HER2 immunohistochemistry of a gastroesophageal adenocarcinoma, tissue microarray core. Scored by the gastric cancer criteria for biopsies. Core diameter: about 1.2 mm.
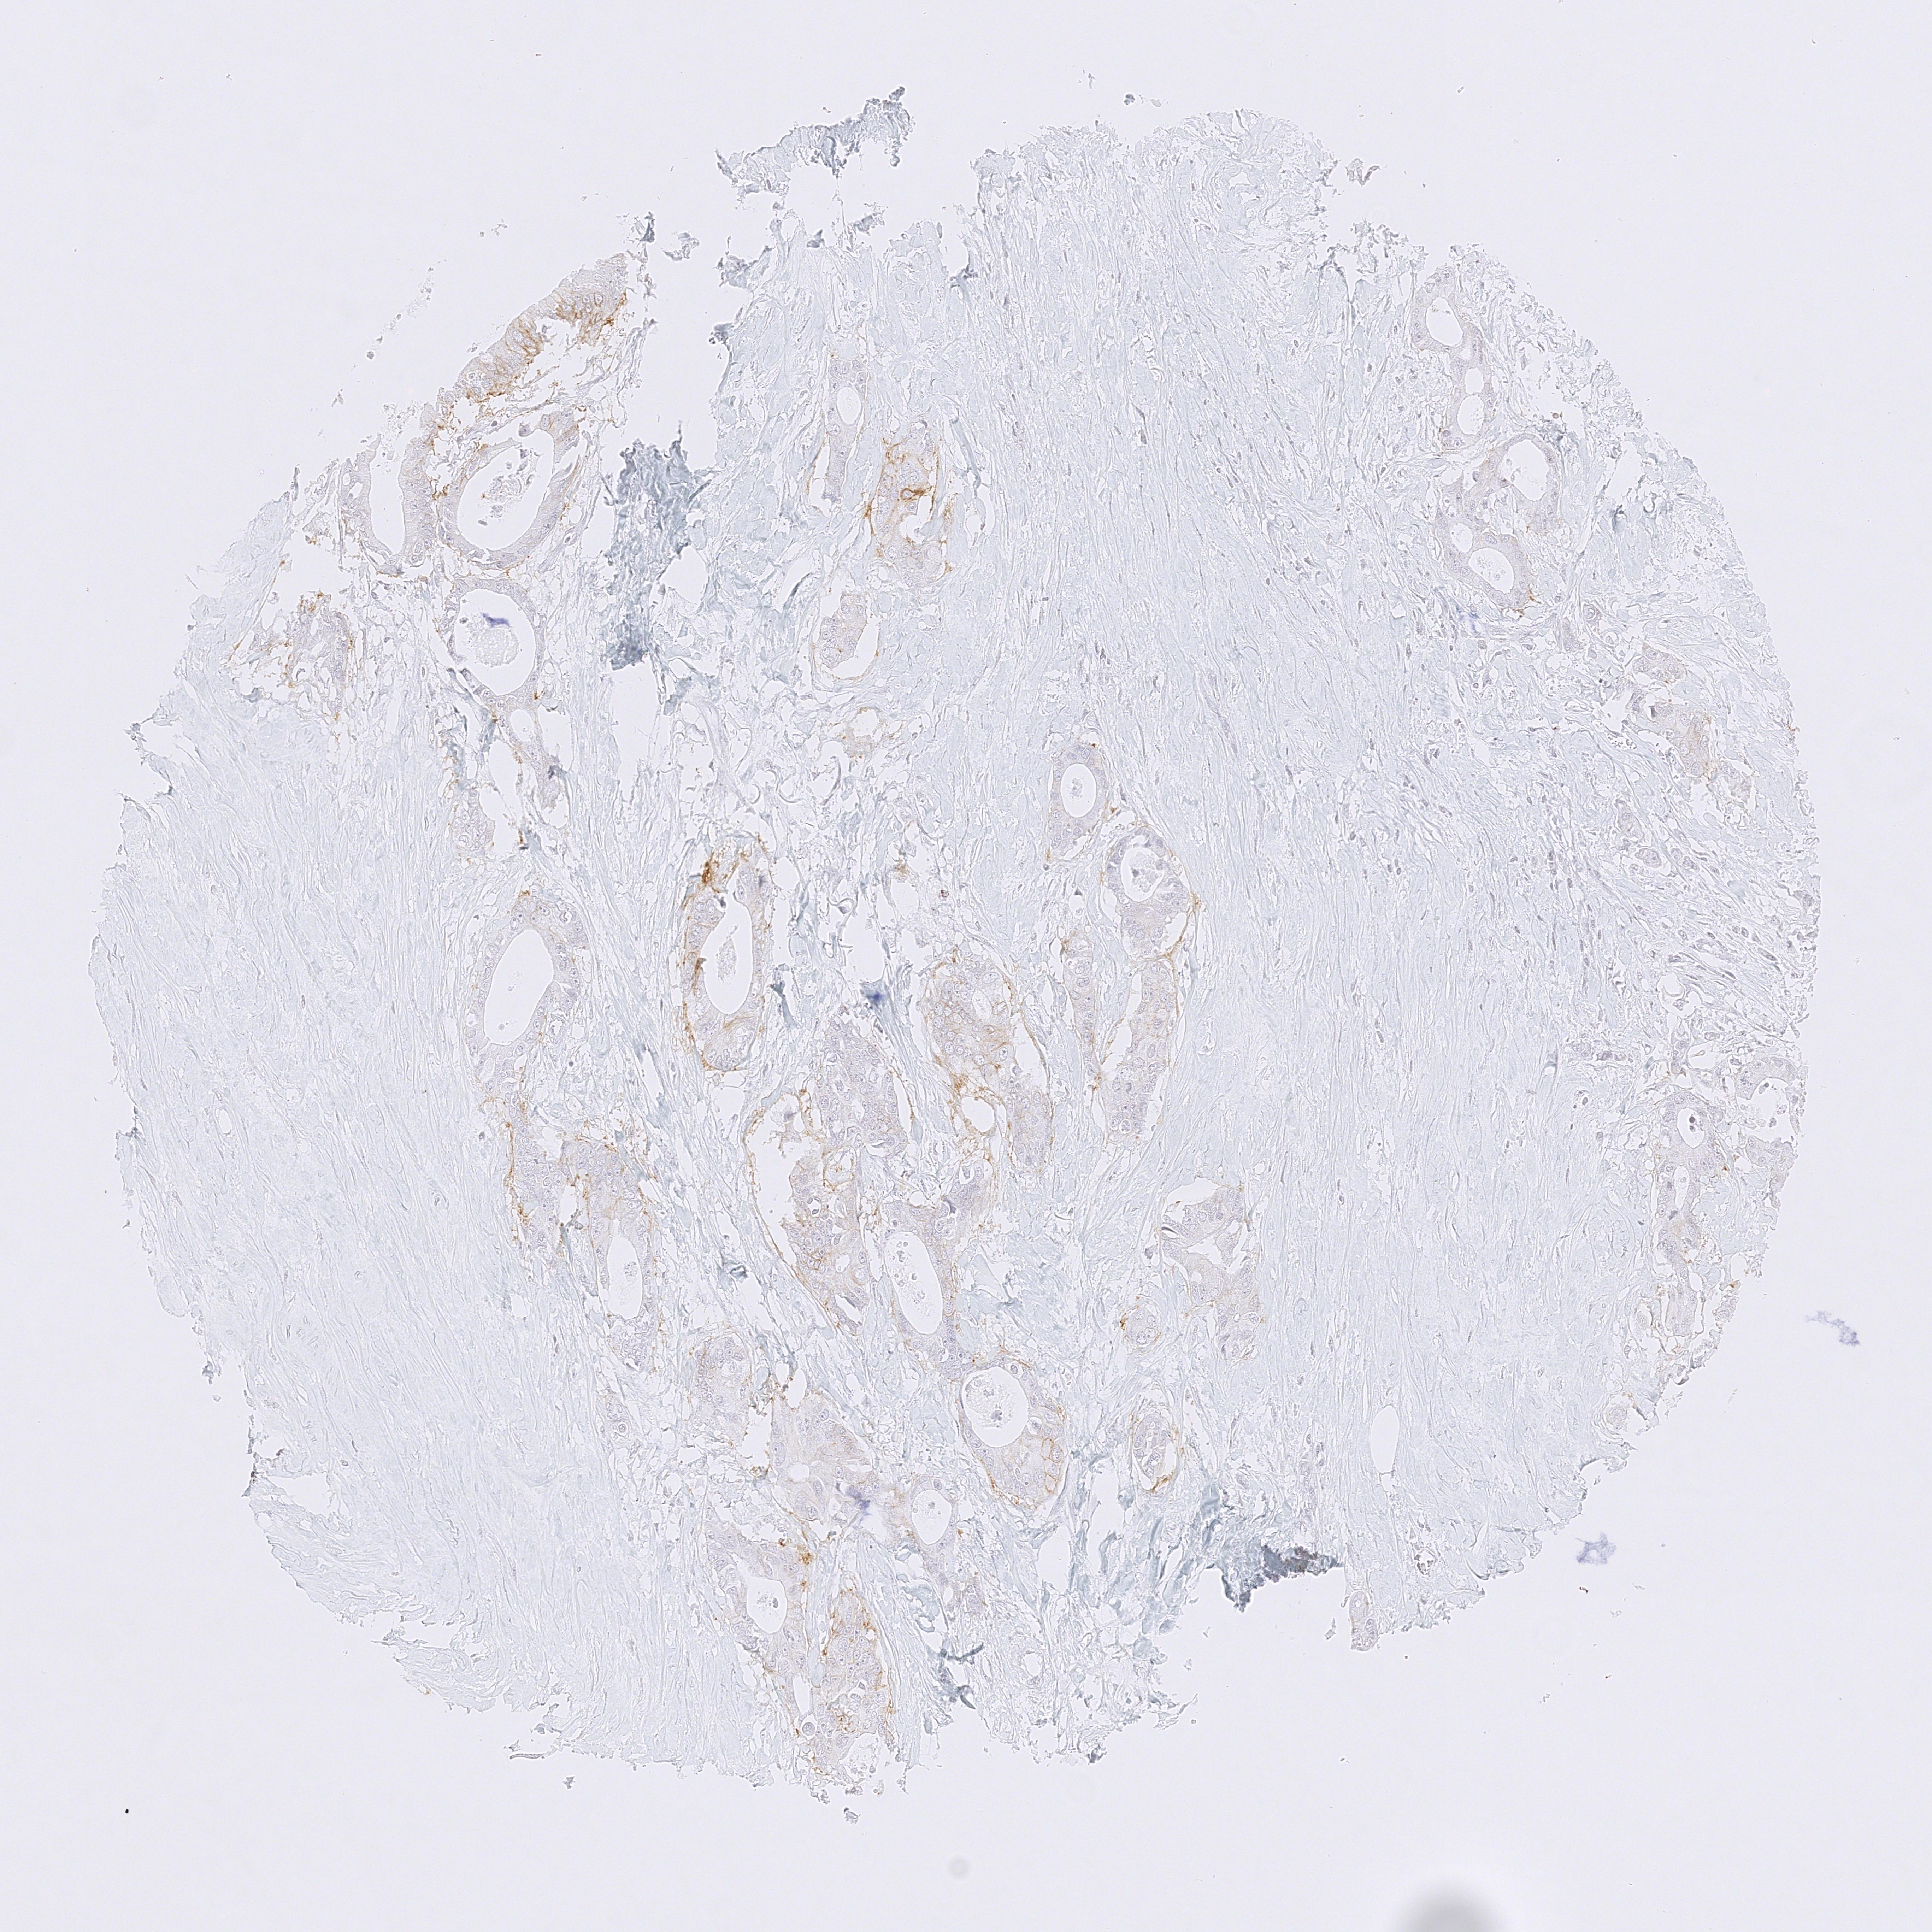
Negative for HER2 by immunohistochemistry (score 1+).